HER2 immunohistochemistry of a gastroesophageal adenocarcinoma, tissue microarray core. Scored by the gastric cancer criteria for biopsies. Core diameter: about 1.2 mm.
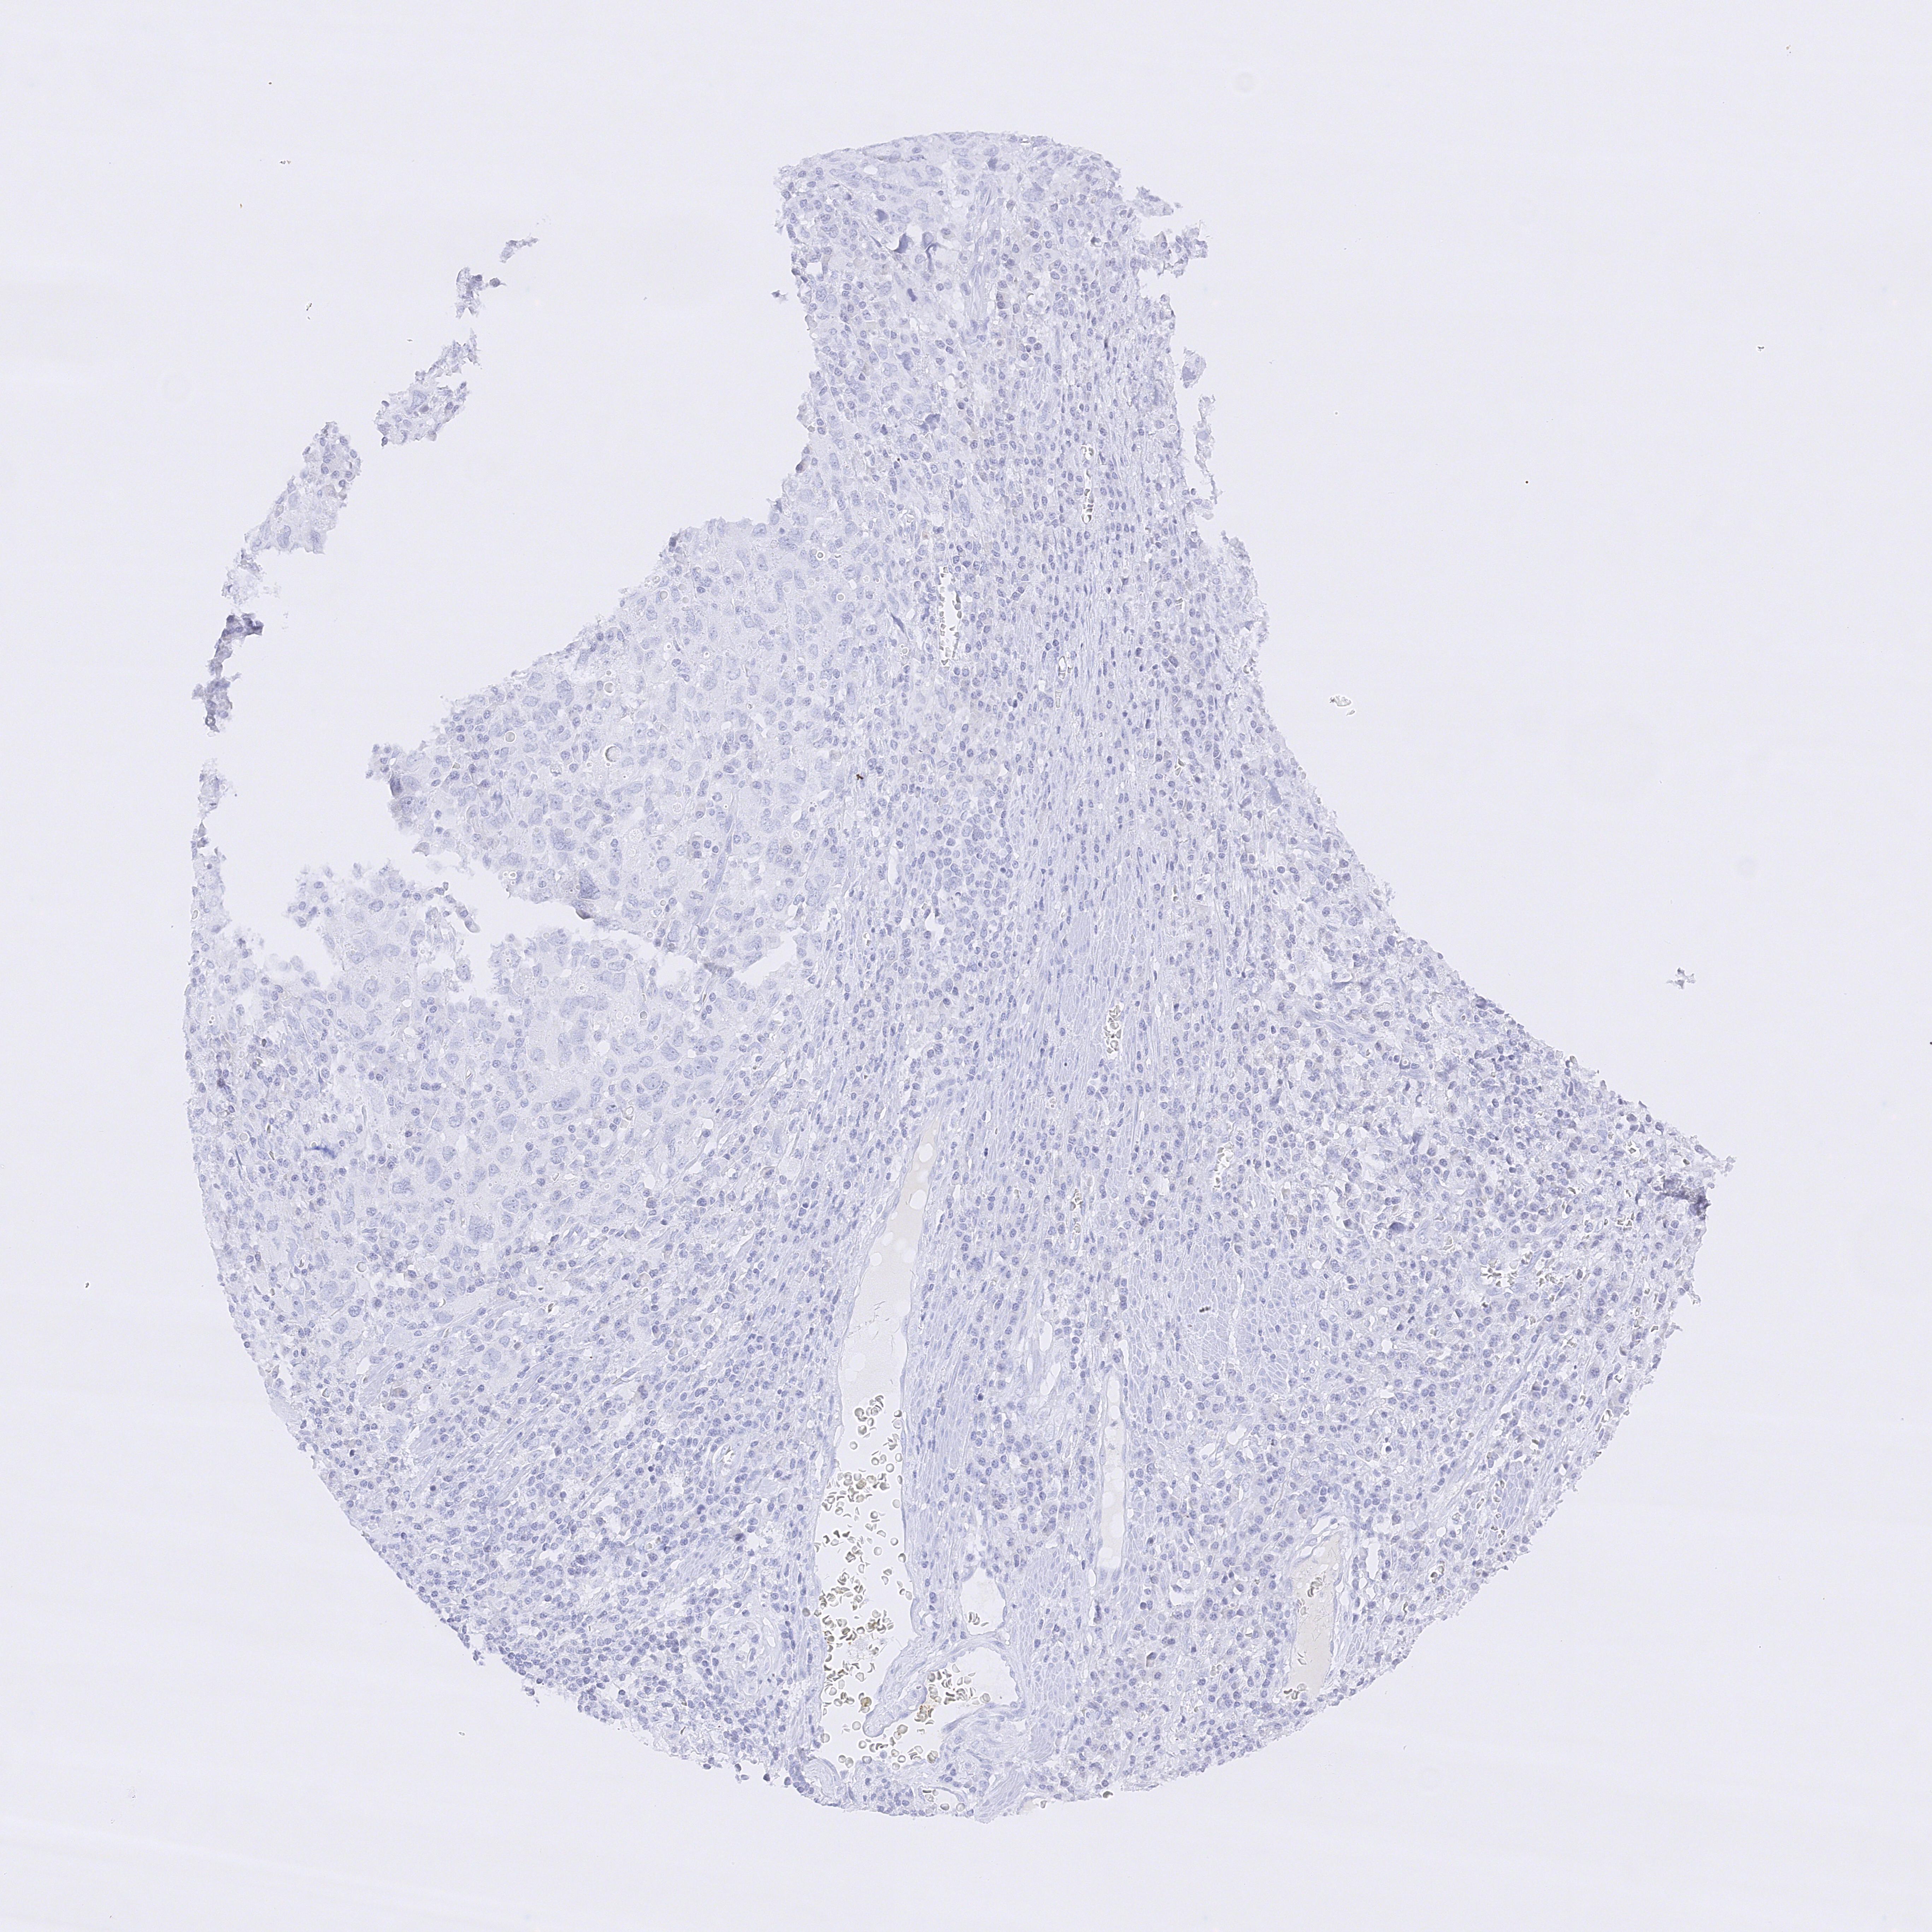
IHC score: 0
Interpretation: negative